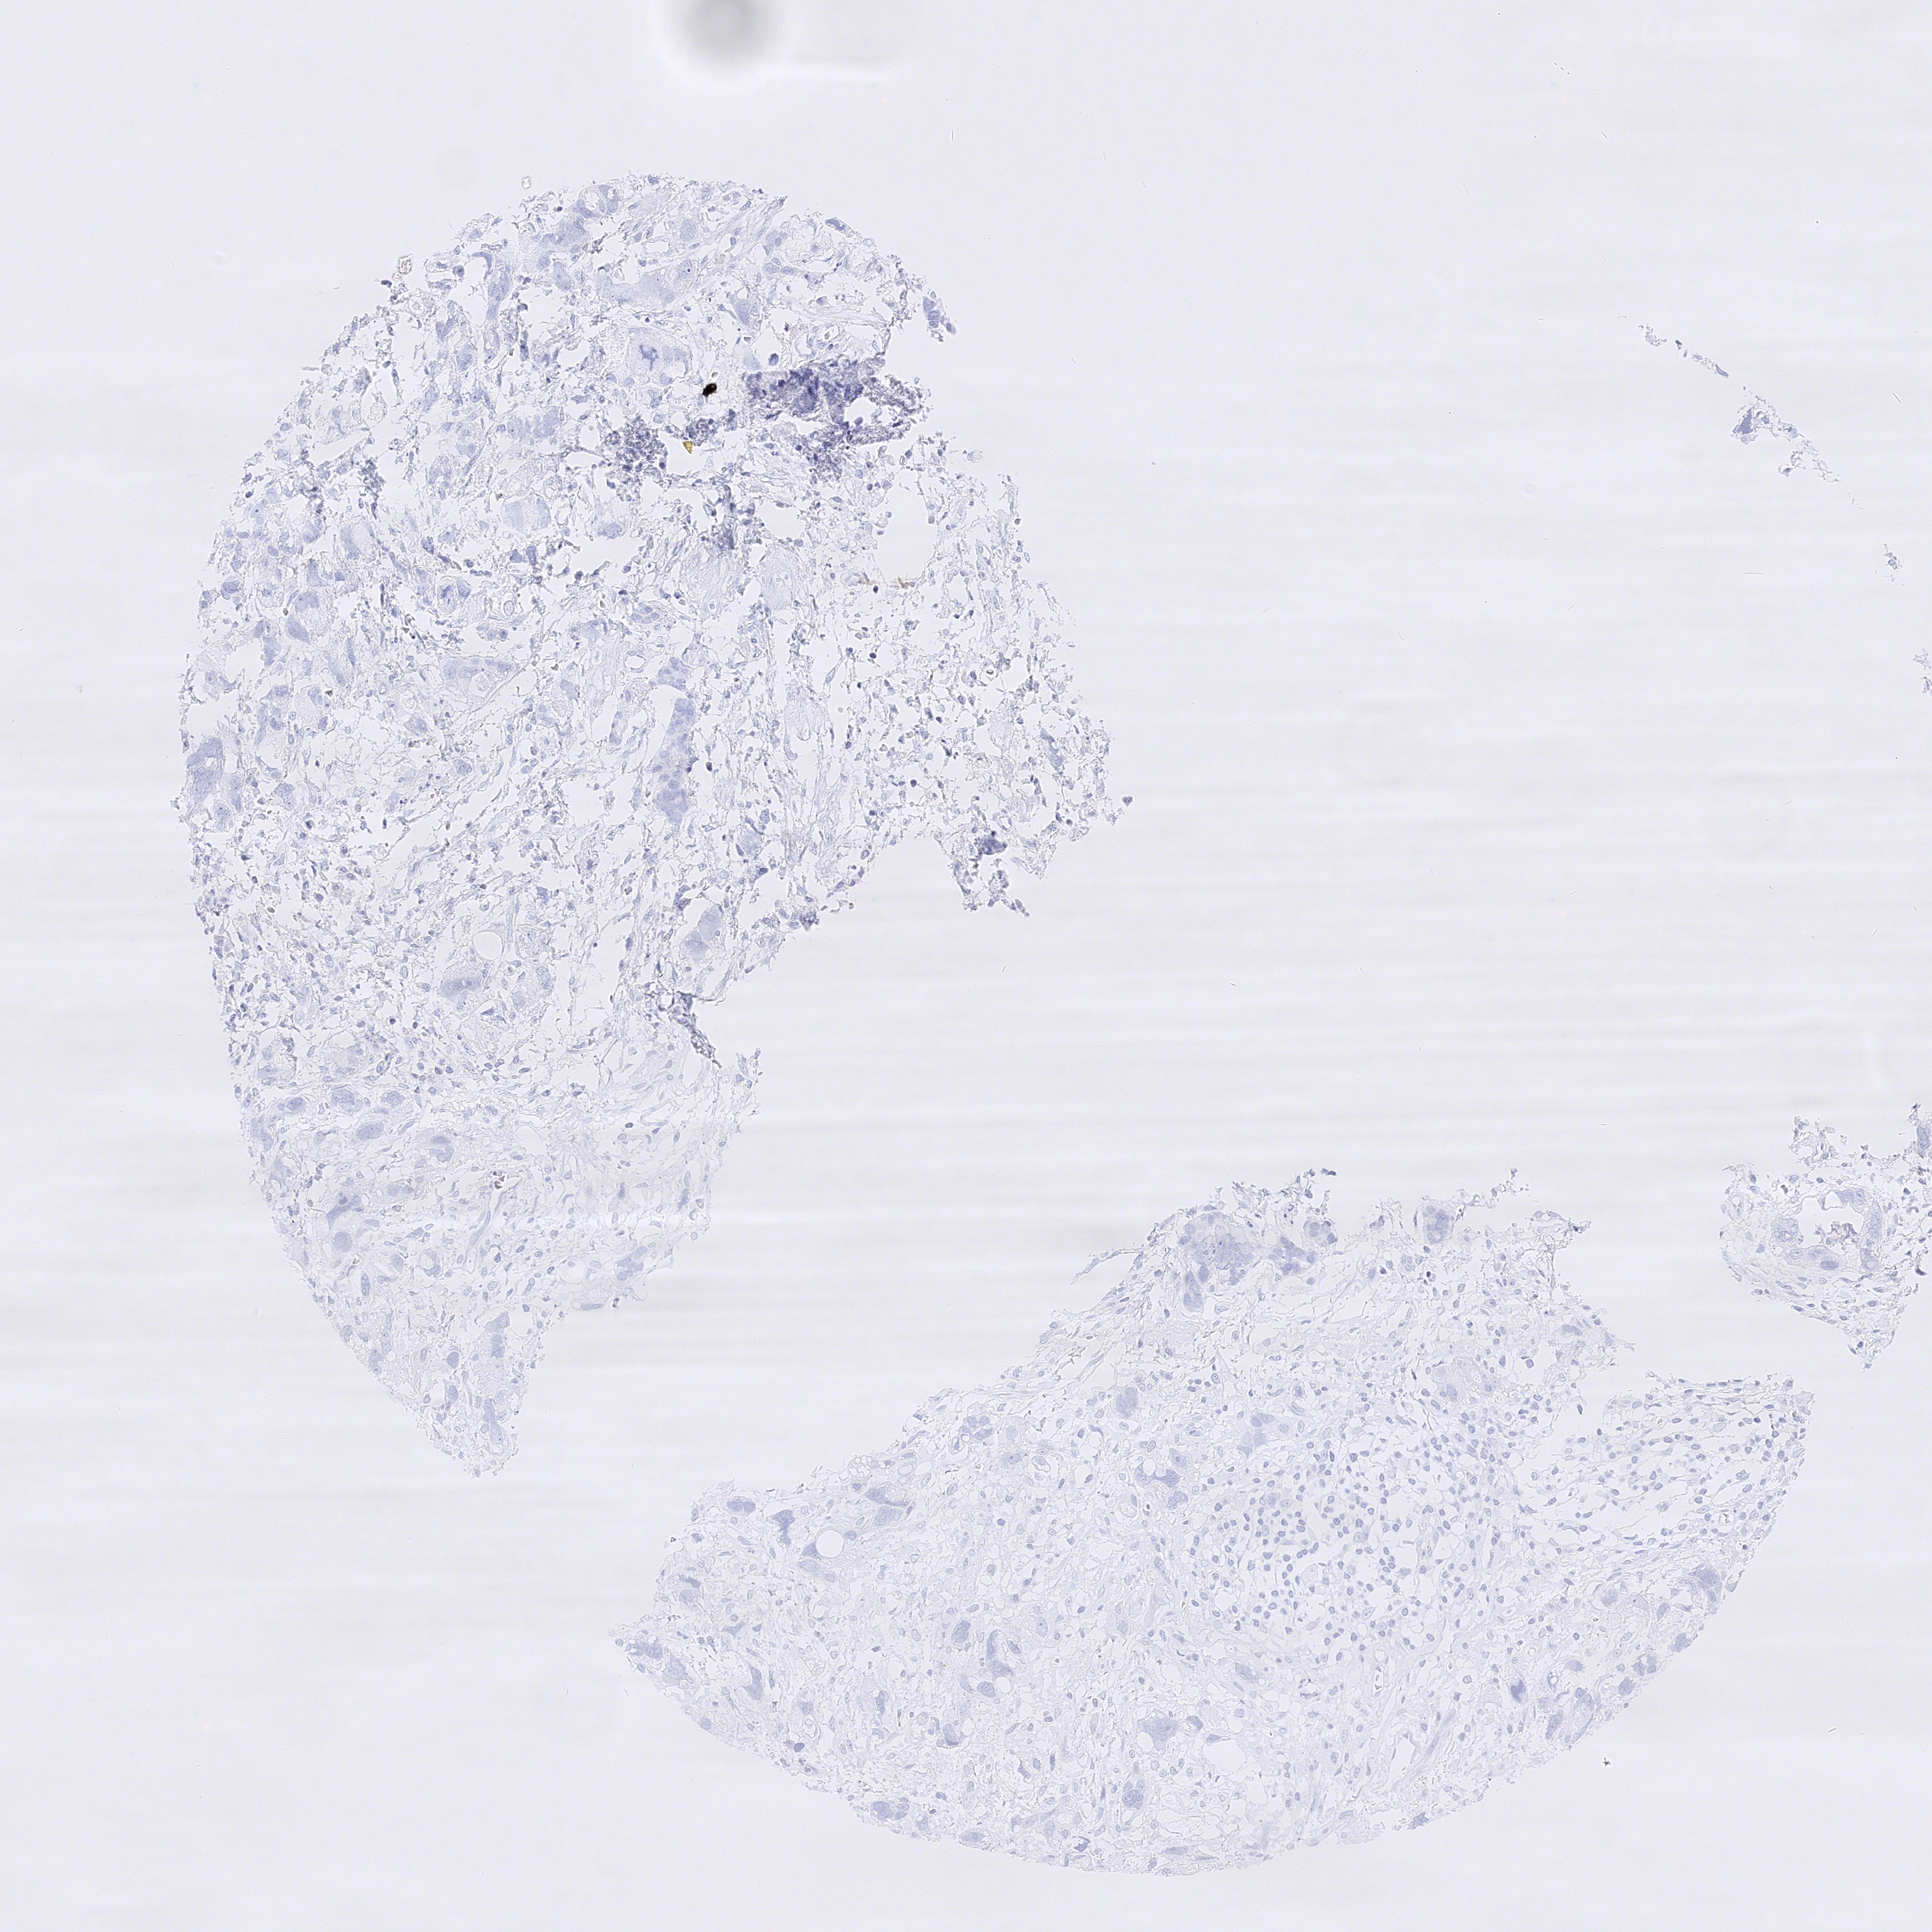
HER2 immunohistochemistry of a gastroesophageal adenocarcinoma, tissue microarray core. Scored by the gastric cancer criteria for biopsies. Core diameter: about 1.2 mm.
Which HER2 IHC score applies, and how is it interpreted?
HER2 score 0, negative.